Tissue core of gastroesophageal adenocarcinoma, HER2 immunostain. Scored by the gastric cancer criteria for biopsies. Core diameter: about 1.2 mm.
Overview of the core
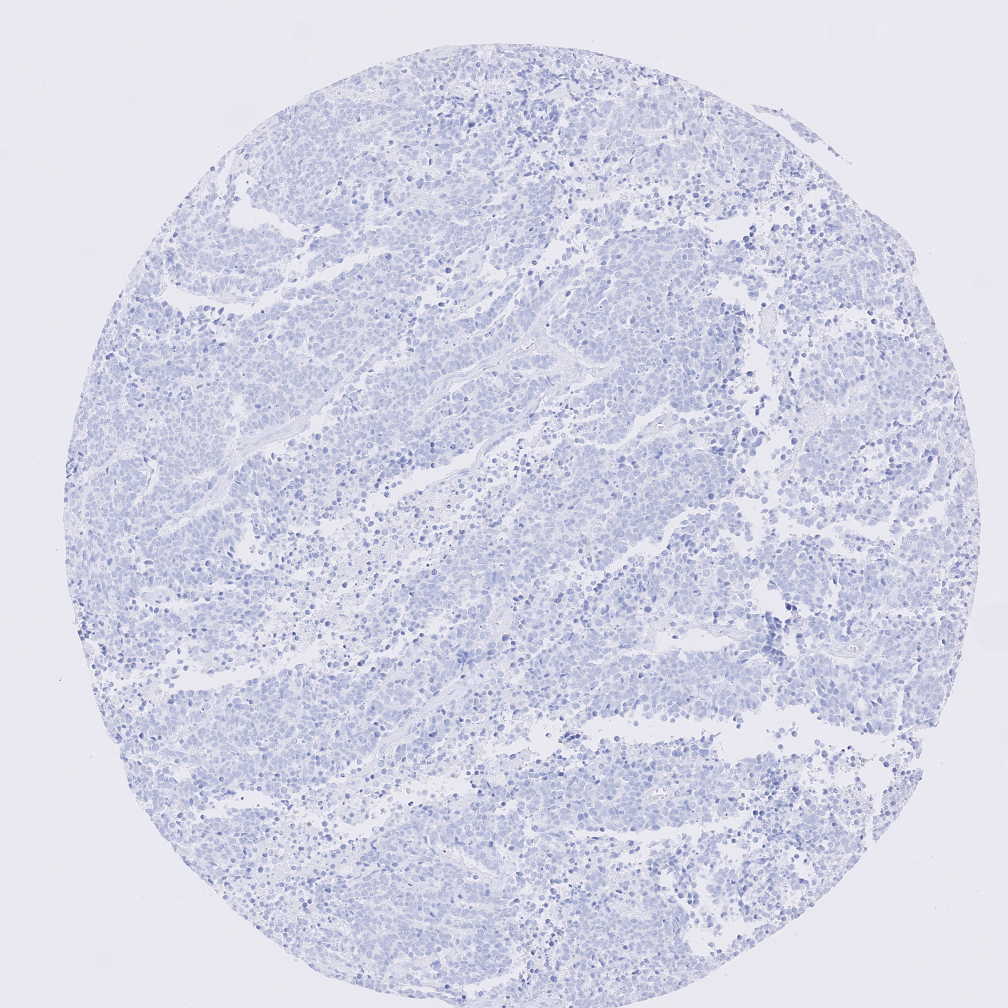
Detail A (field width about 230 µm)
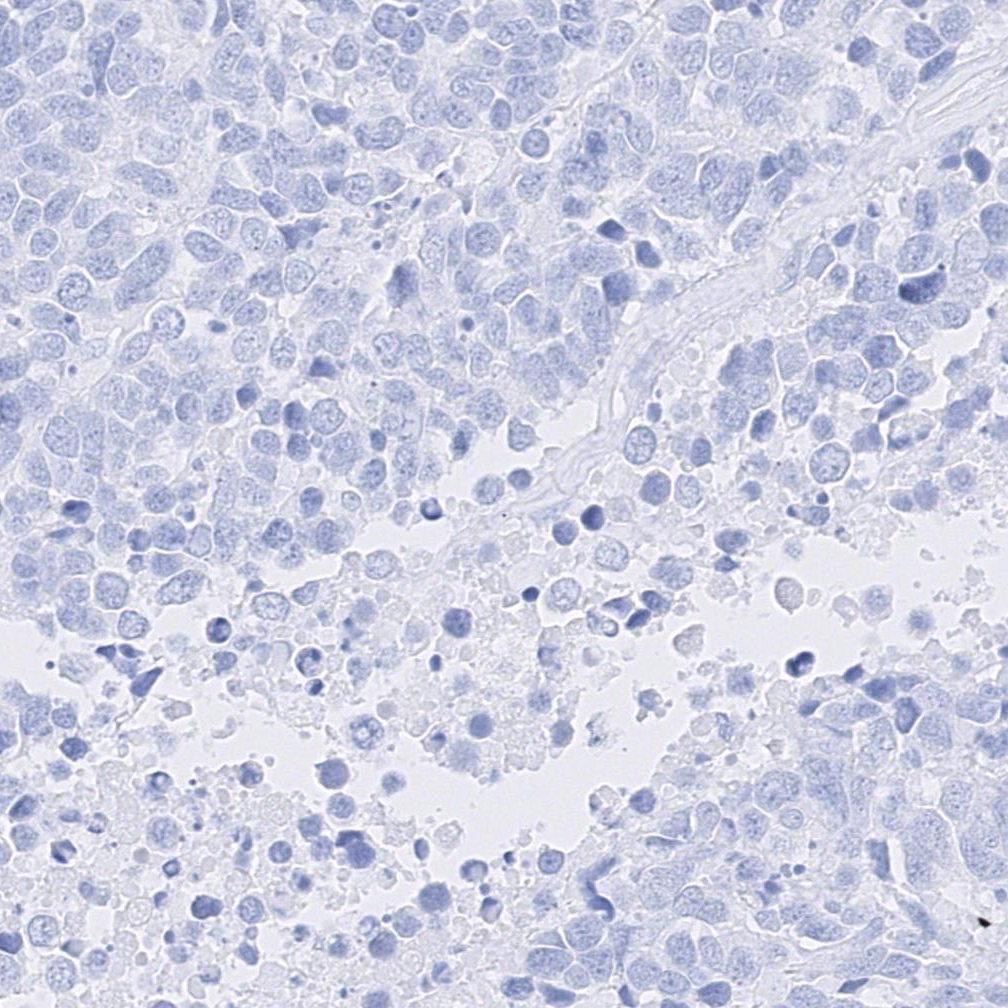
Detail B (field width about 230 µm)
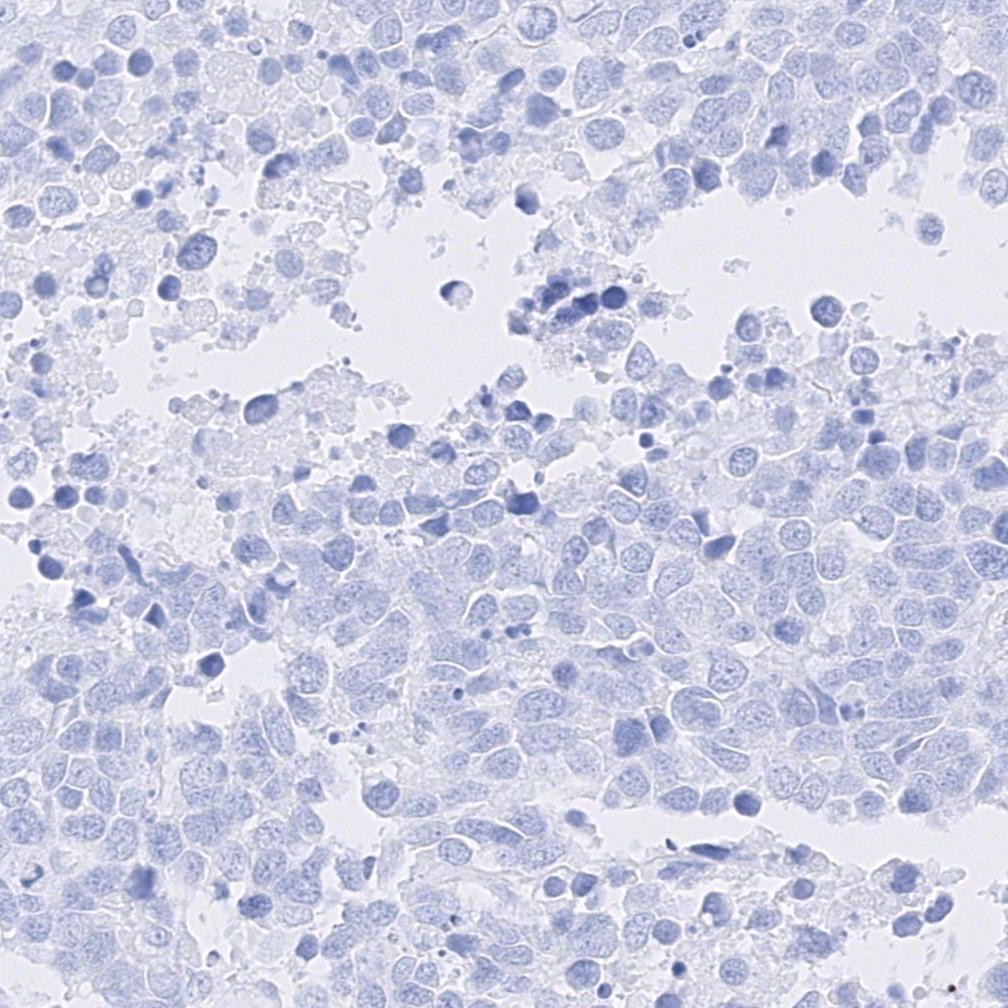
HER2 IHC score: 0
Interpretation: negative